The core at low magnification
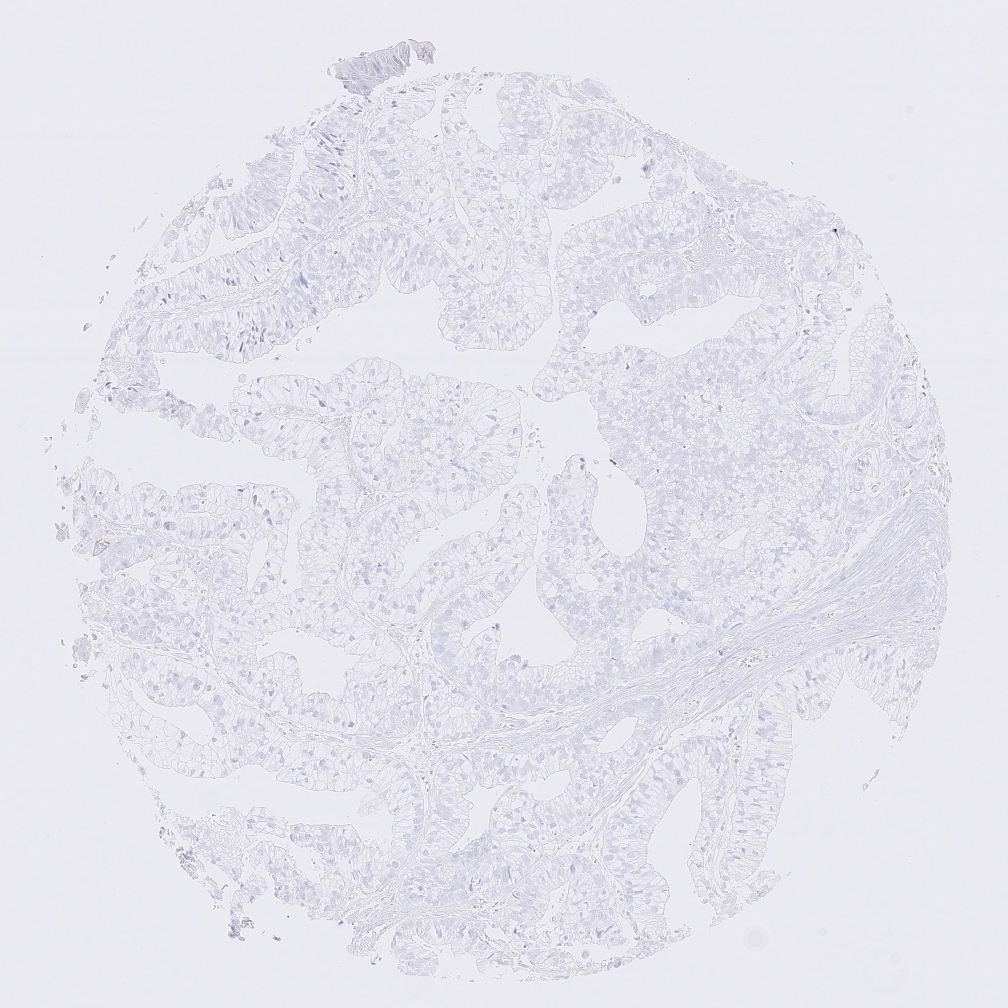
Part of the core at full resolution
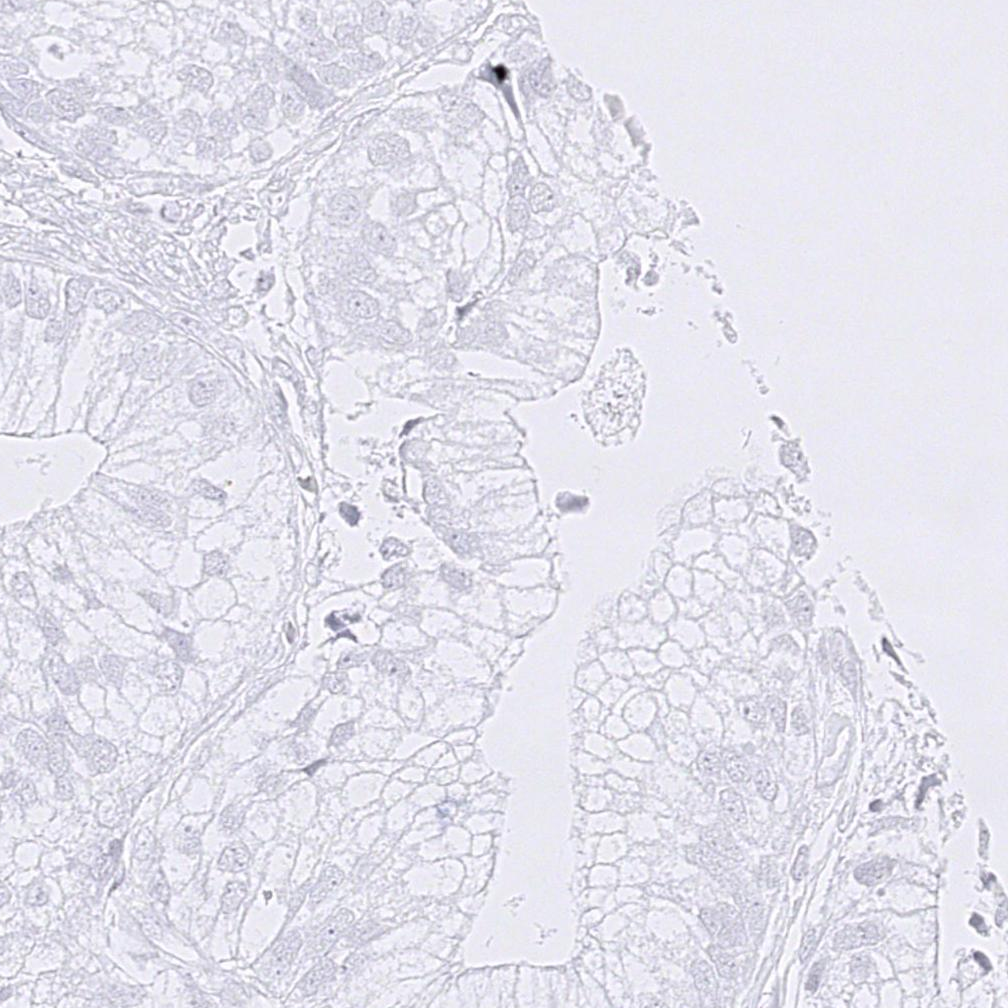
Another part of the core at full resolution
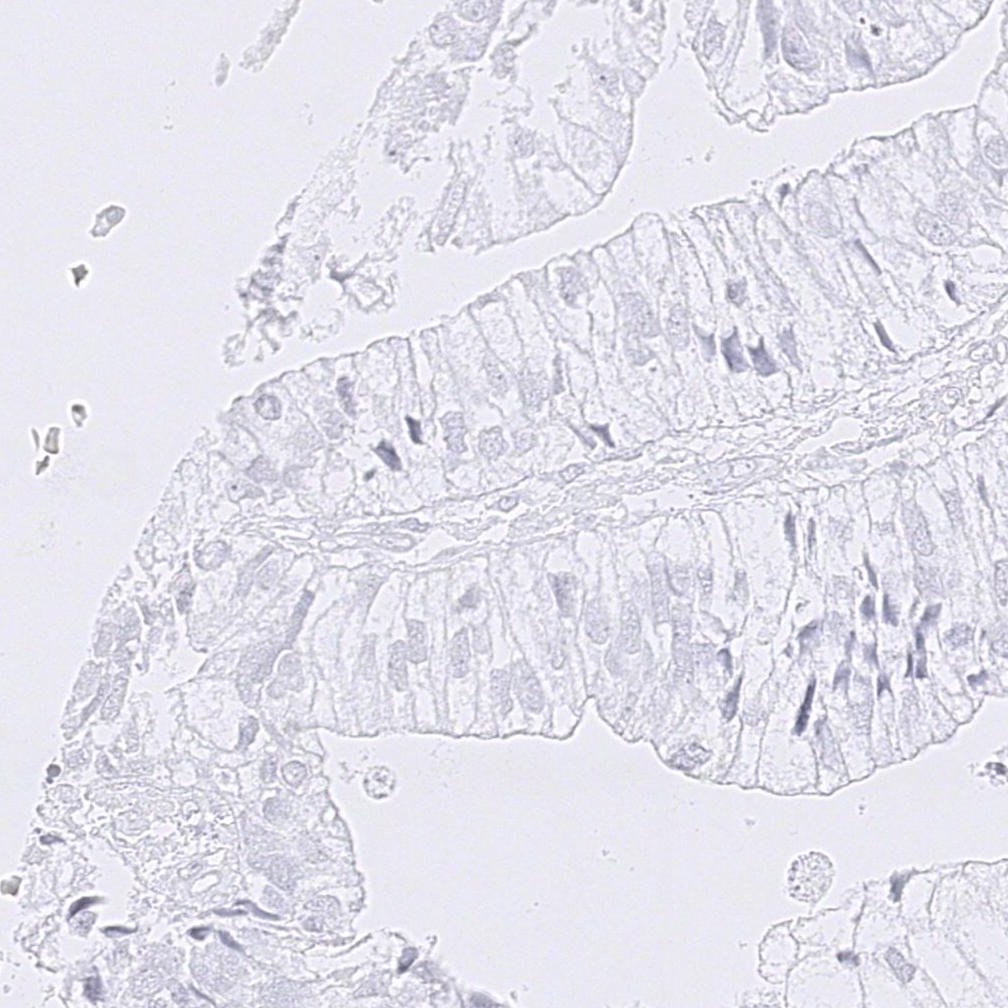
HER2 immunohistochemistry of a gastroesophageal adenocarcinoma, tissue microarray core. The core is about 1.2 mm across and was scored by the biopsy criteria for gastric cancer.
HER2 score: 0 (negative).